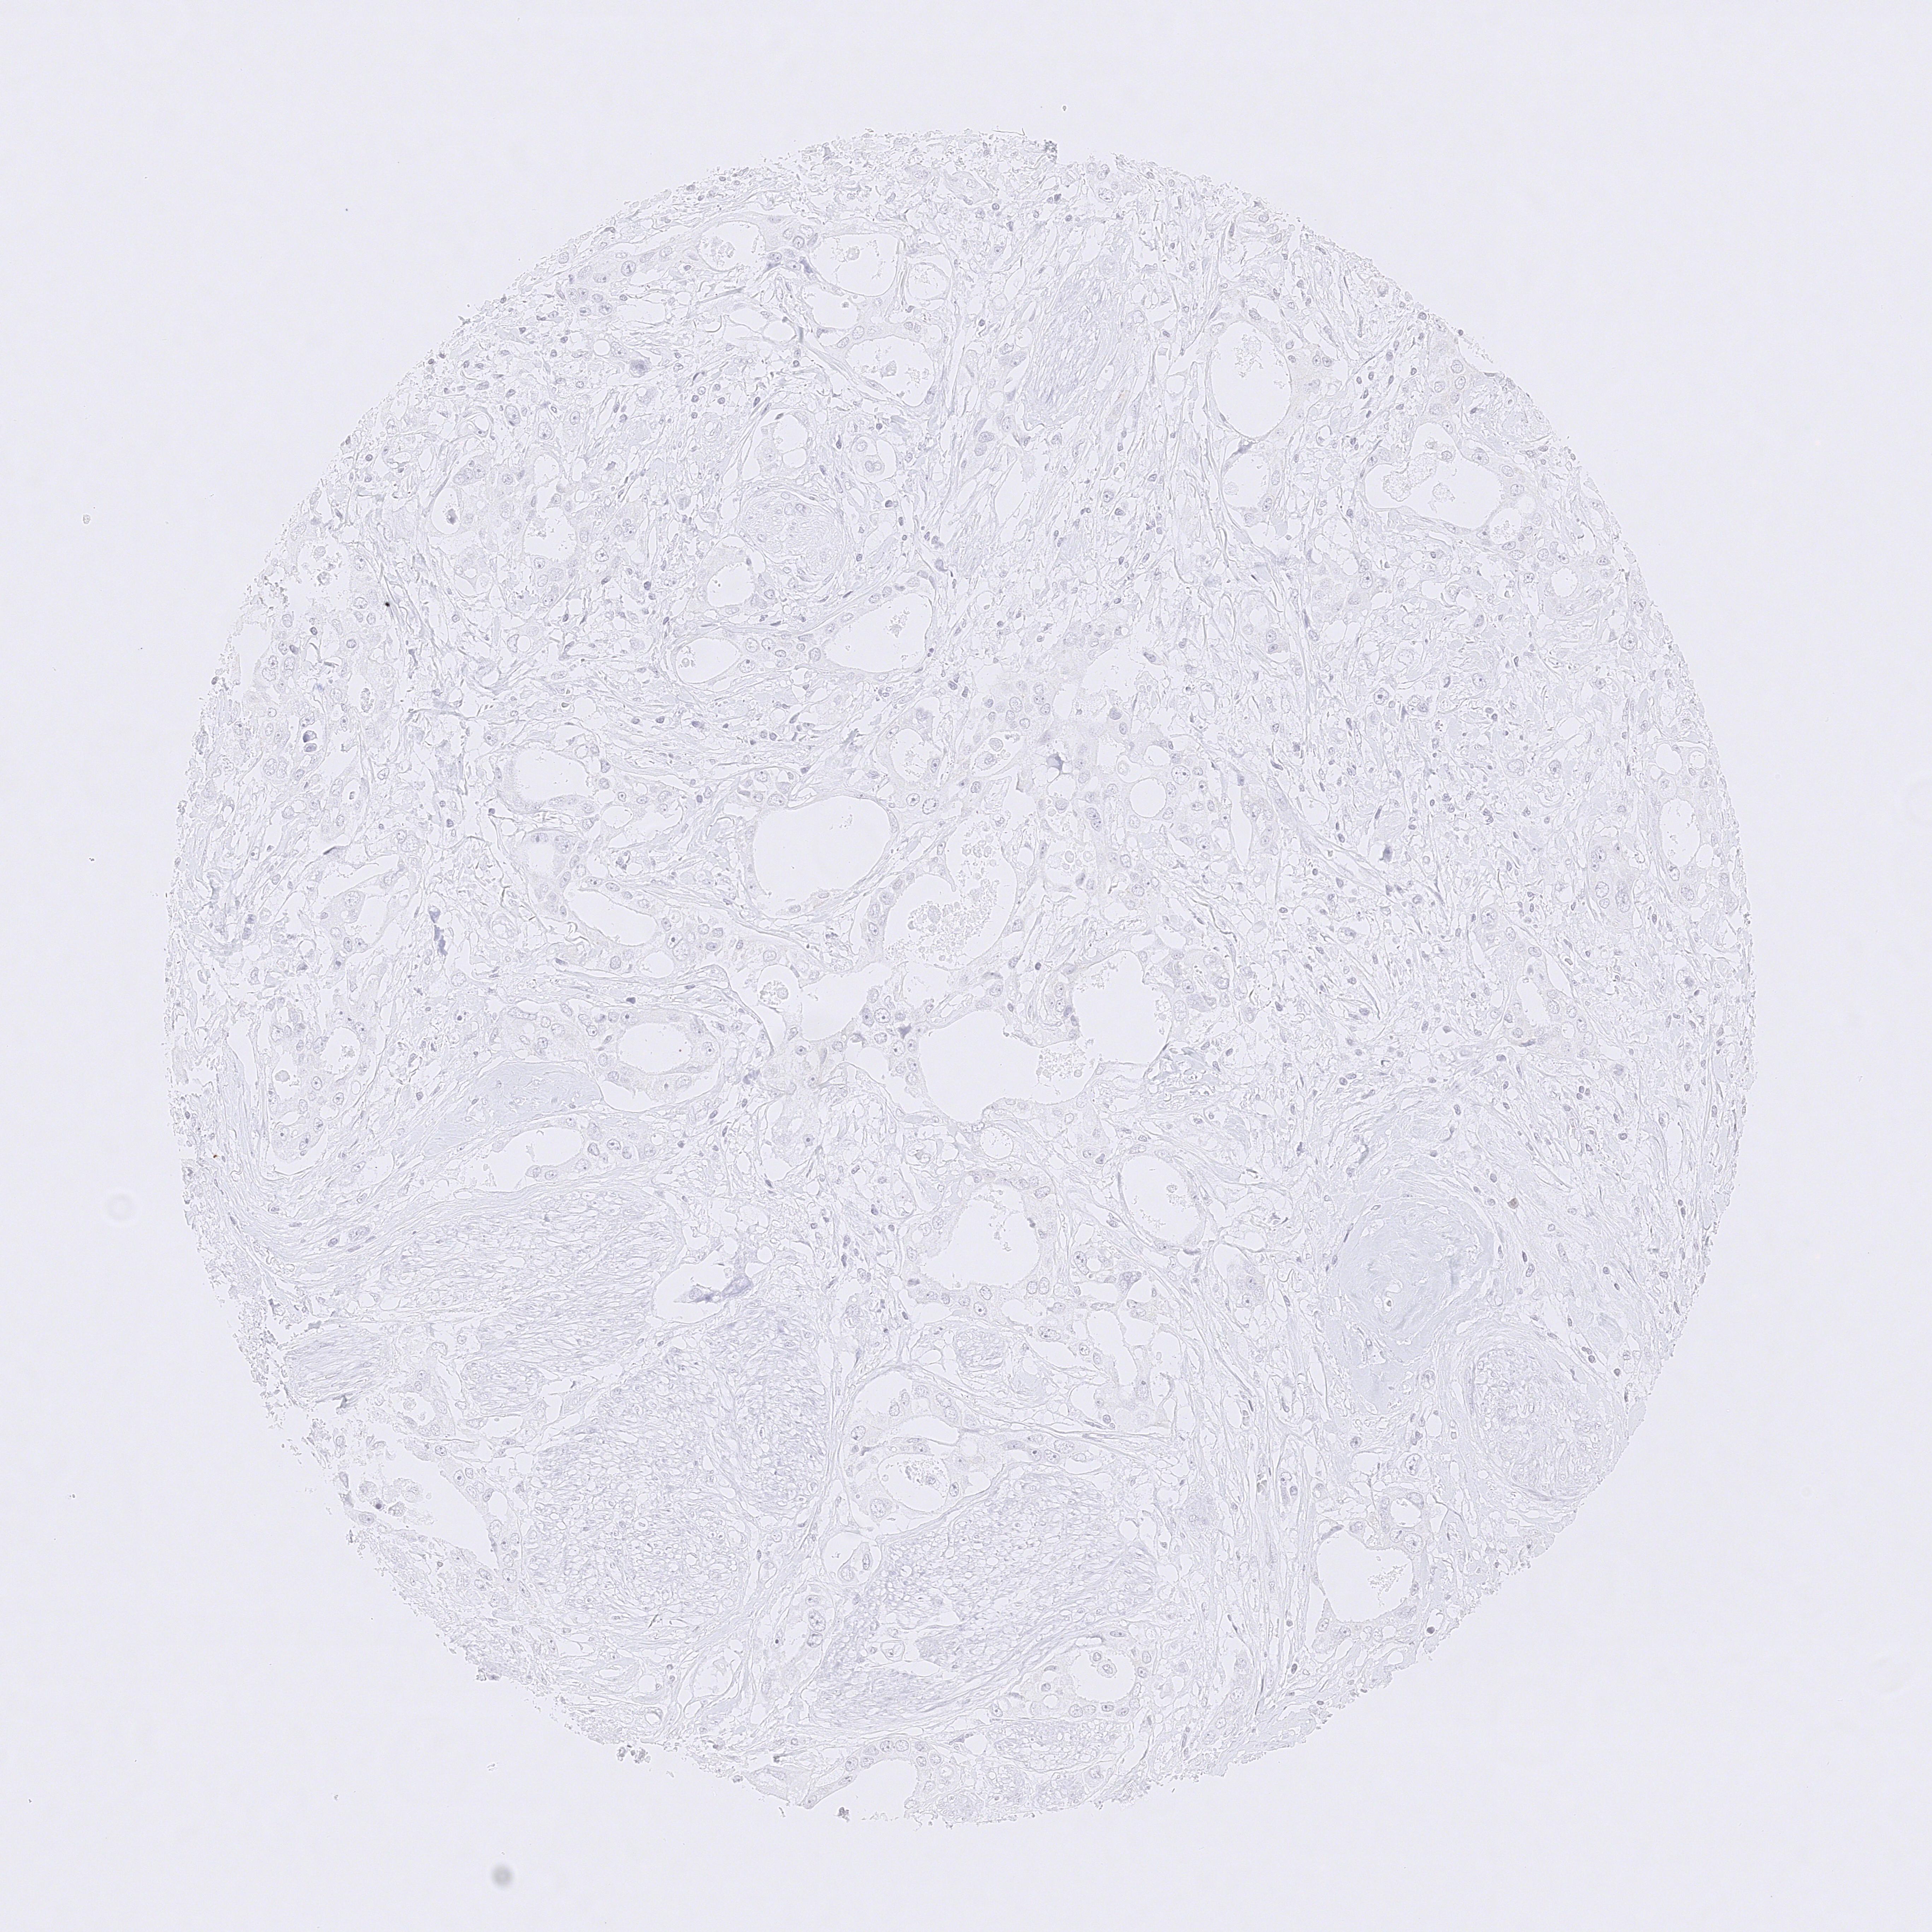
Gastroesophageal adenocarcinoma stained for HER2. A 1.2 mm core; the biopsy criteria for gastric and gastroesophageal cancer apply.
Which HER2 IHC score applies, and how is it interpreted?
Negative for HER2 by immunohistochemistry (score 0).